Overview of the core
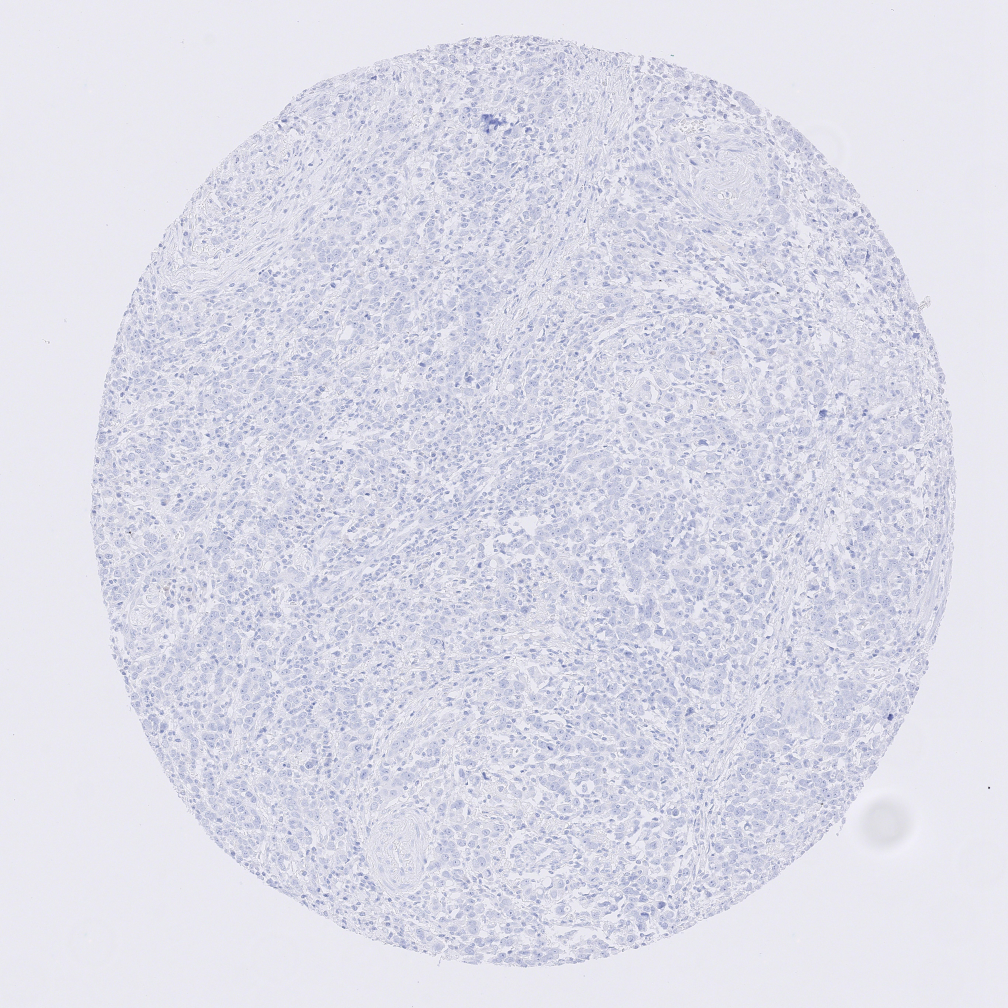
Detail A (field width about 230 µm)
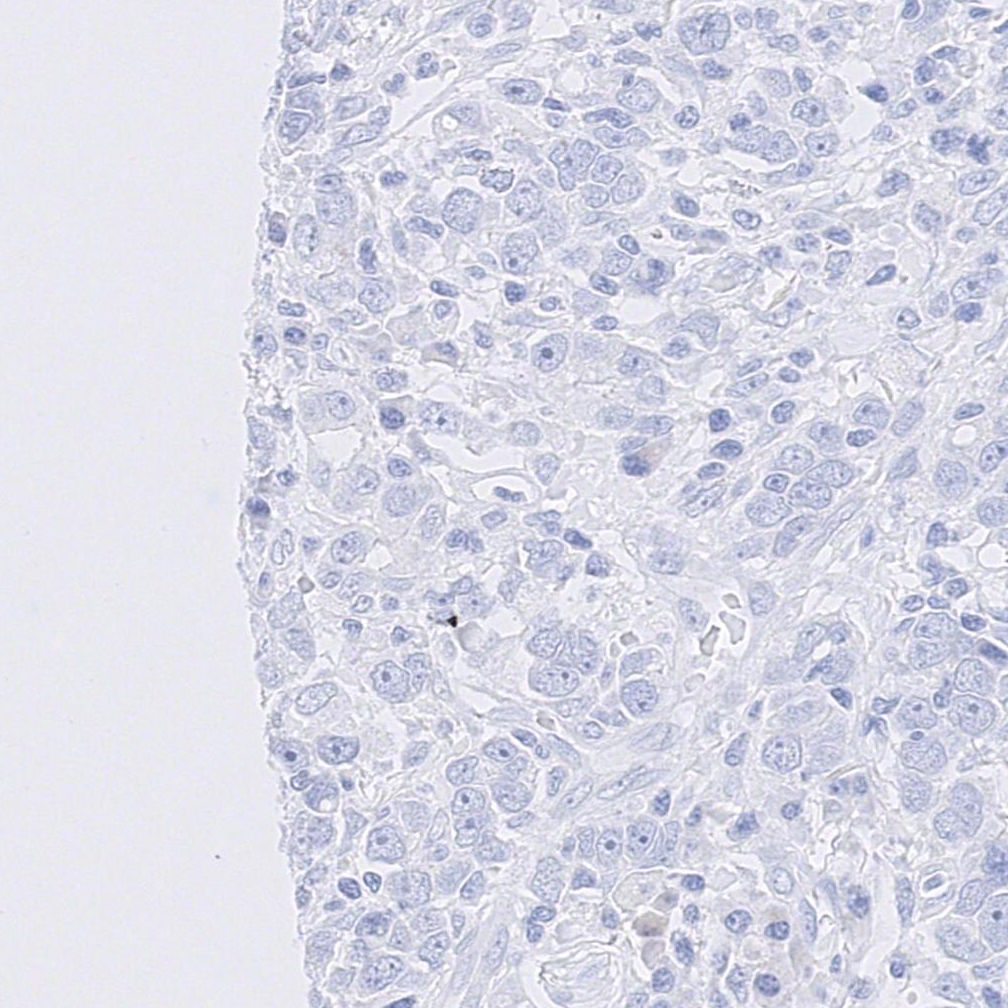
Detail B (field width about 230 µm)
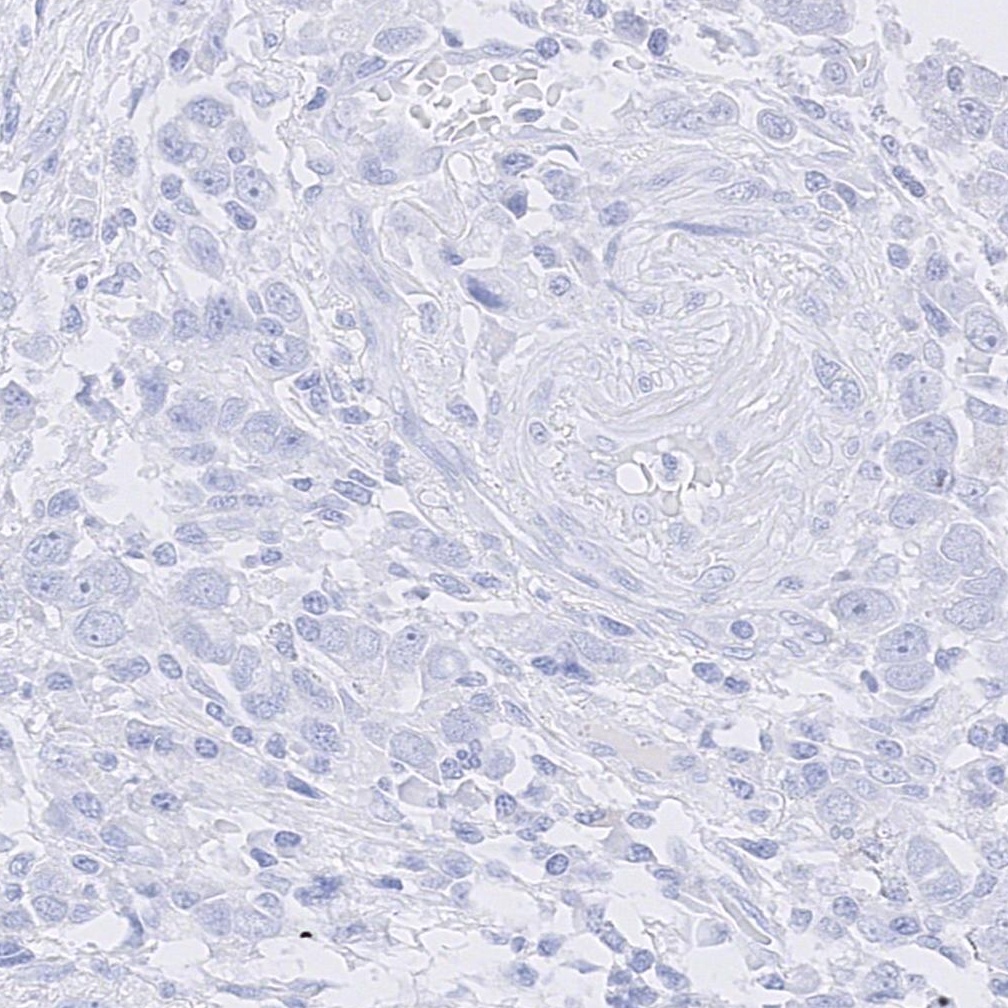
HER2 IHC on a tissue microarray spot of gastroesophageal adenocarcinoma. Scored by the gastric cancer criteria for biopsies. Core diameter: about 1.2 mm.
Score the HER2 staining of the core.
Negative for HER2 by immunohistochemistry (score 0).